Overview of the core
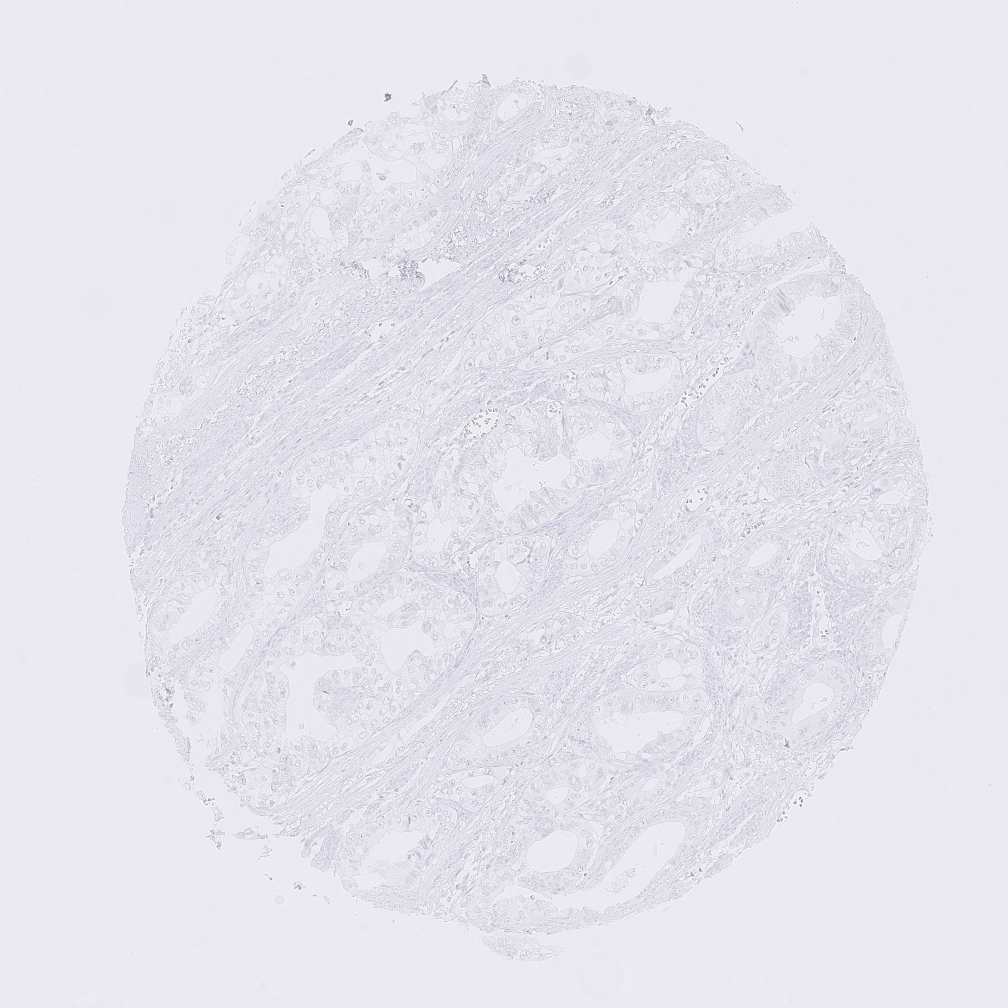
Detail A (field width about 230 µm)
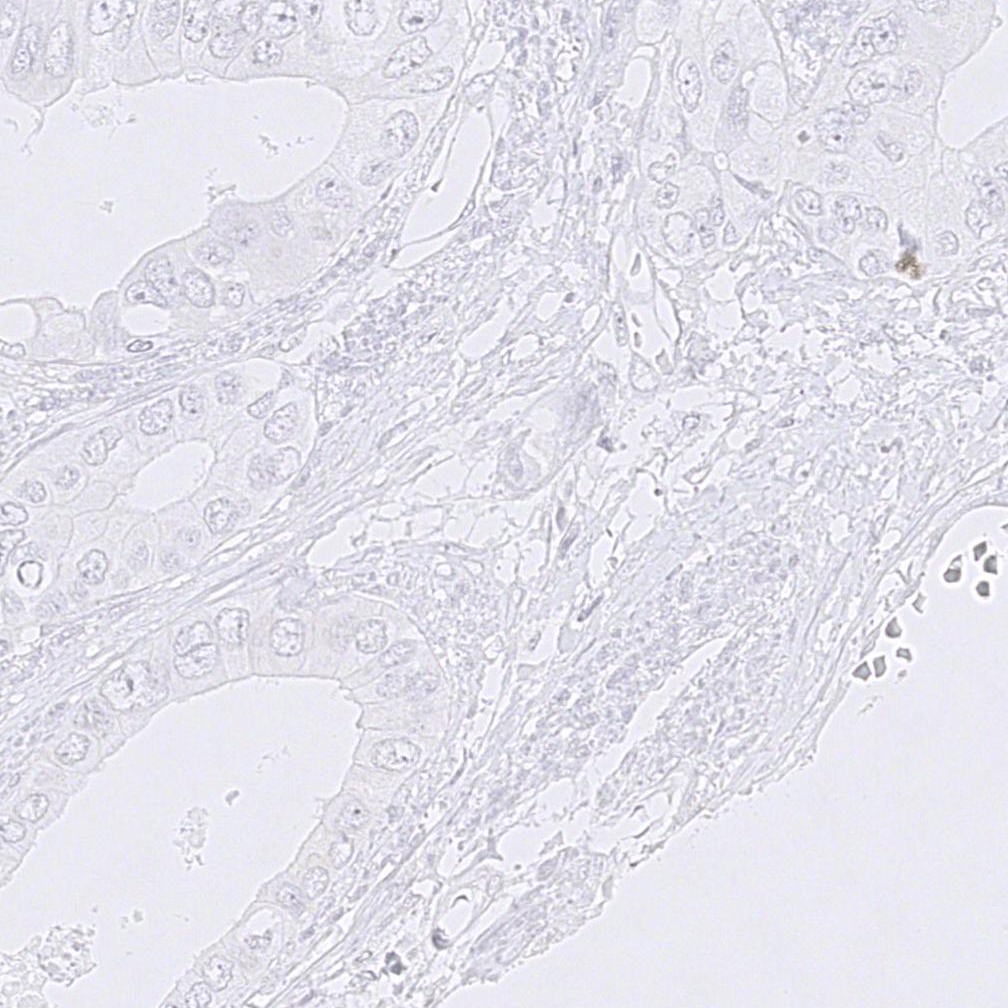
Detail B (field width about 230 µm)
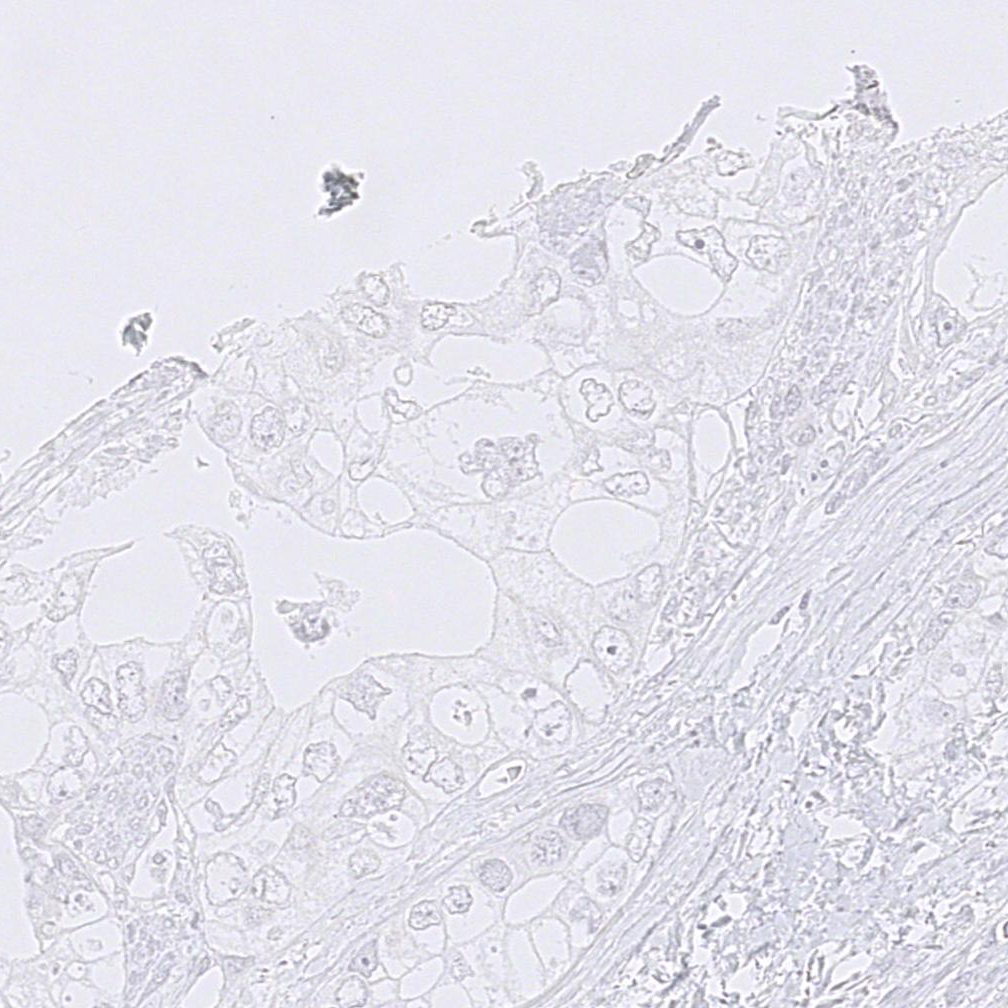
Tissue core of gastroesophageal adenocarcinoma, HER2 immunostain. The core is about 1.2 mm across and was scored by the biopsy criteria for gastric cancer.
{"her2_score": "0", "interpretation": "negative"}